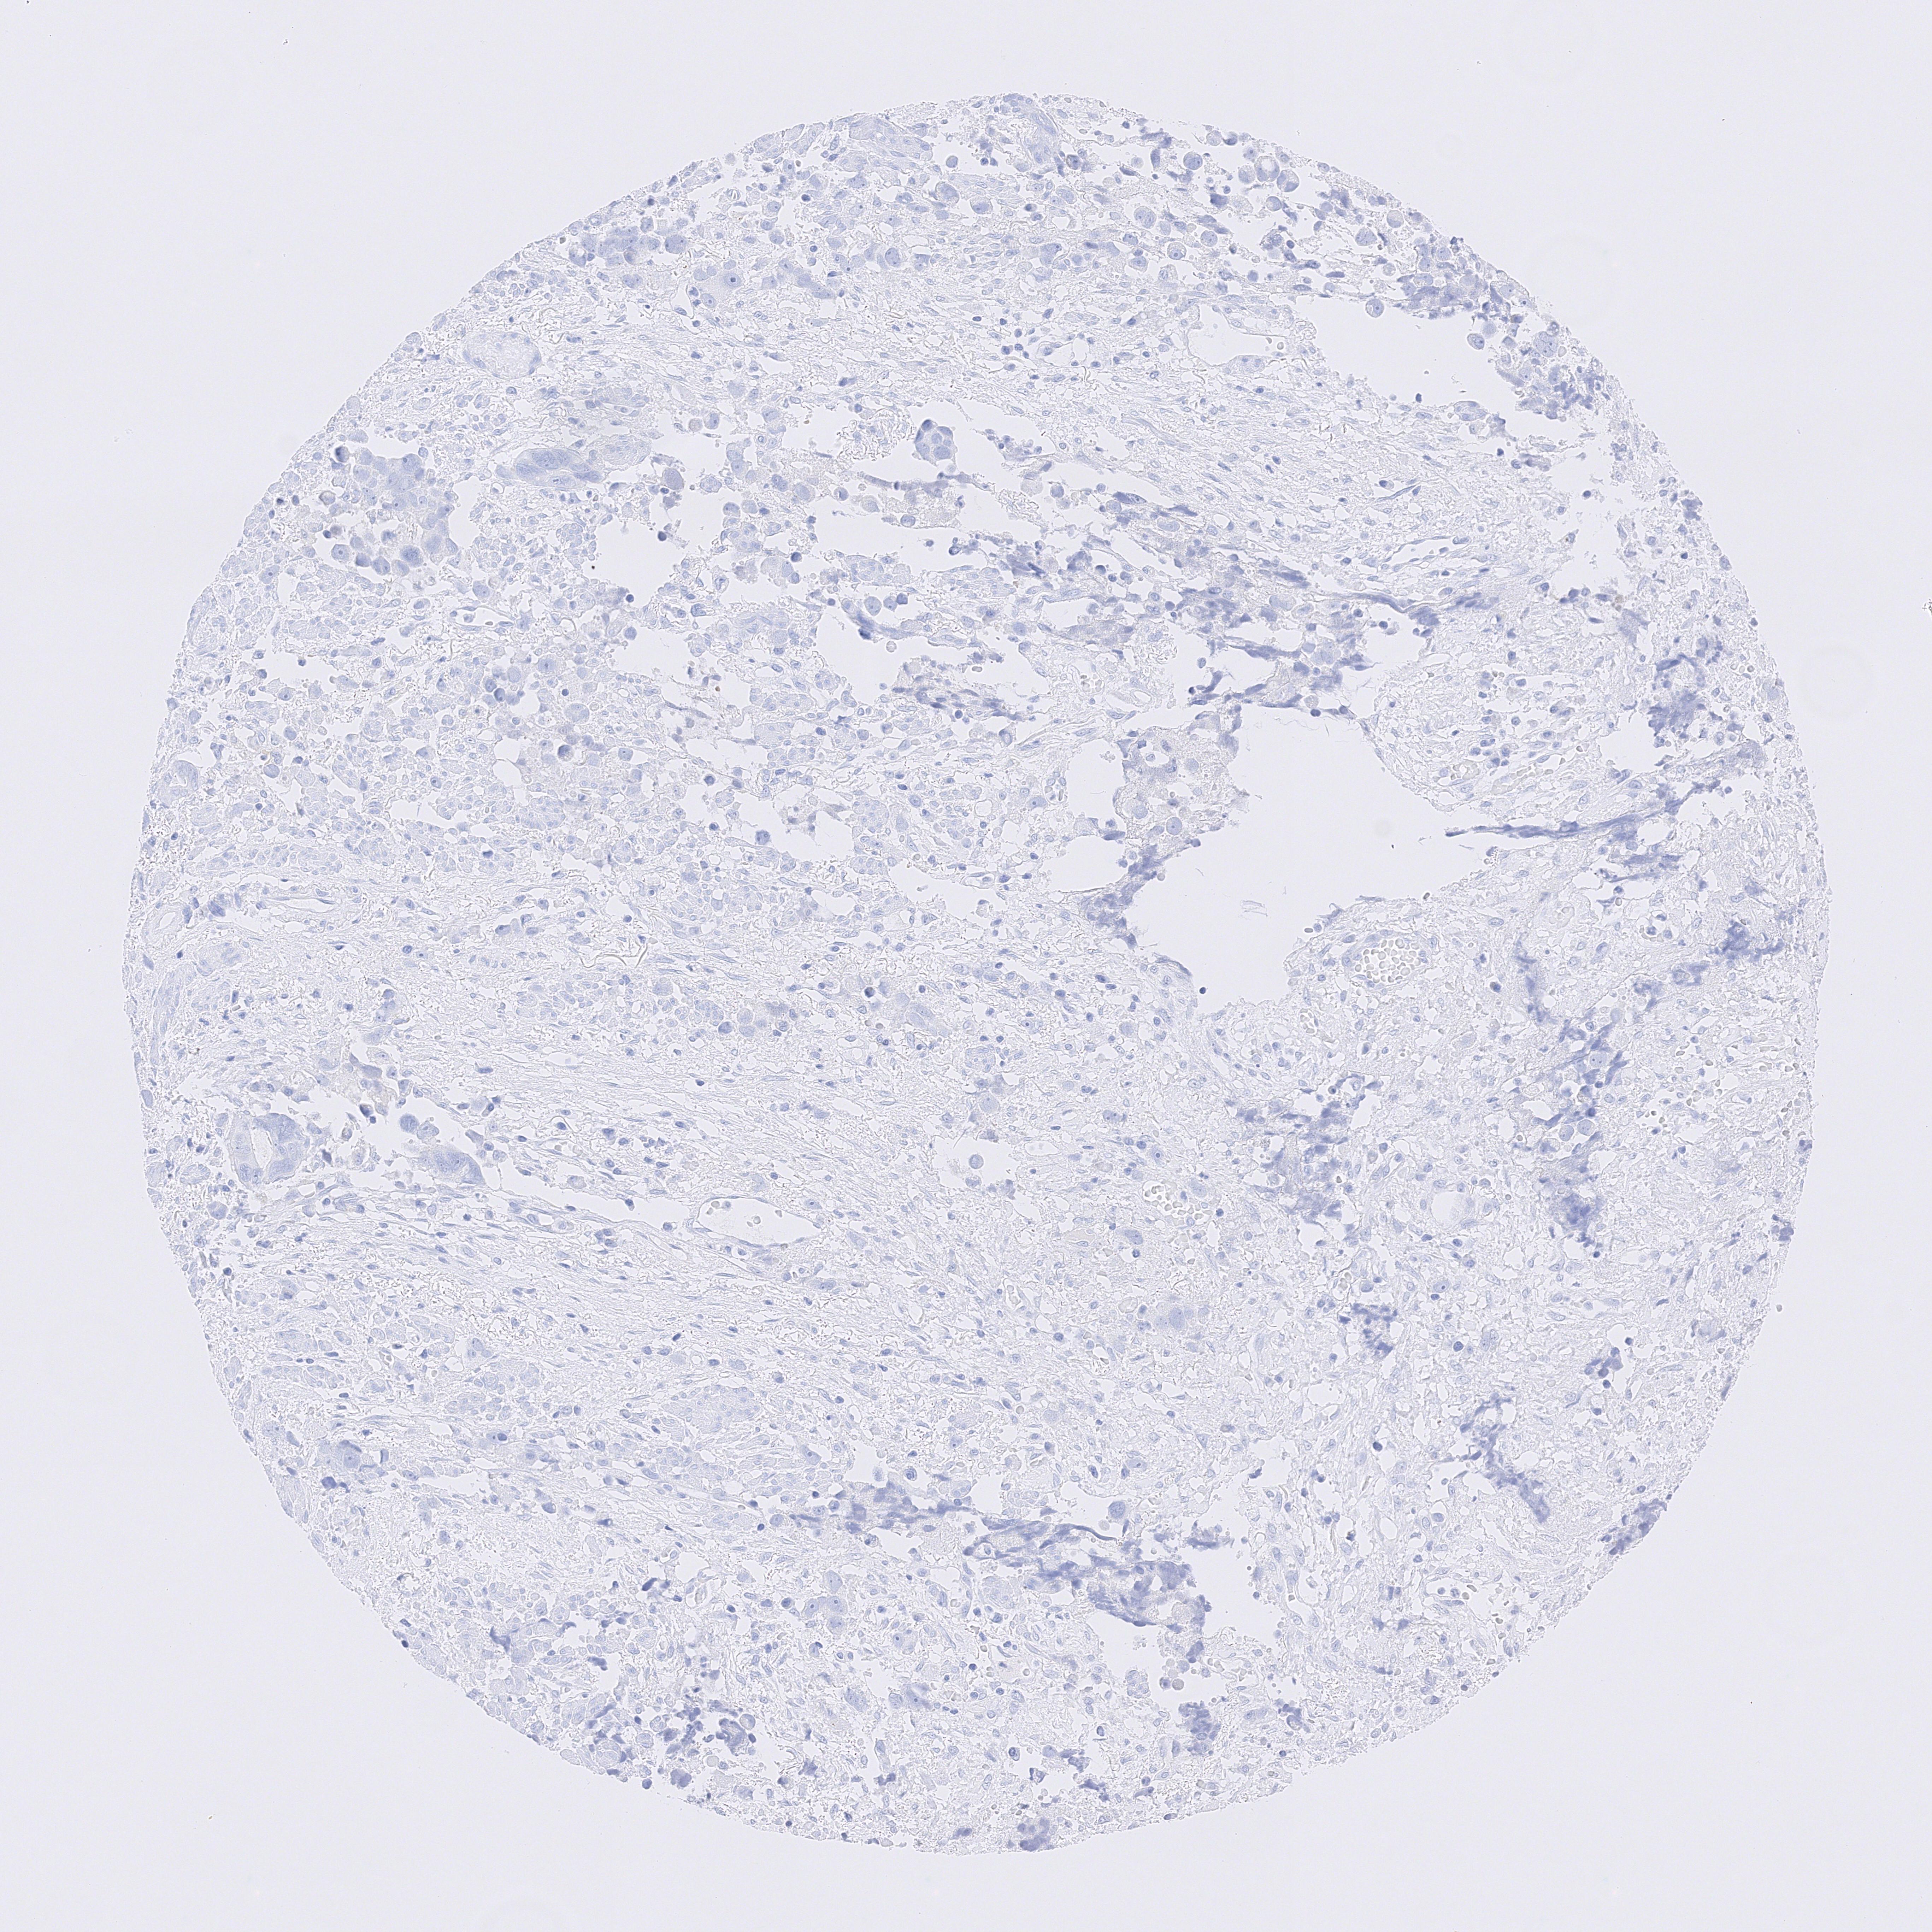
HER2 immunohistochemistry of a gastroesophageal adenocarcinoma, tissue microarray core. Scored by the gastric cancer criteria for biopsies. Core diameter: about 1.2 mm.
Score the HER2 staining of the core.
HER2 score 0, defined as no membrane staining, or staining in fewer than 5 tumor cells. The result is negative.